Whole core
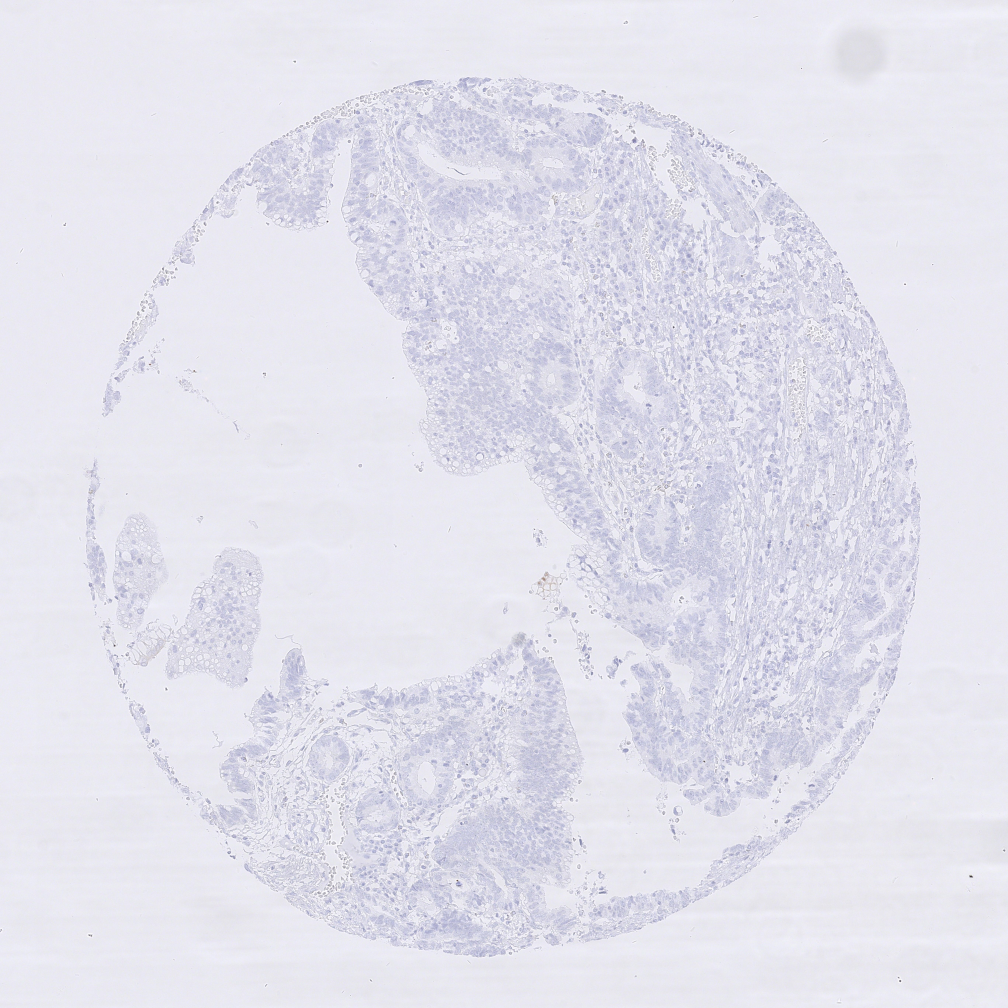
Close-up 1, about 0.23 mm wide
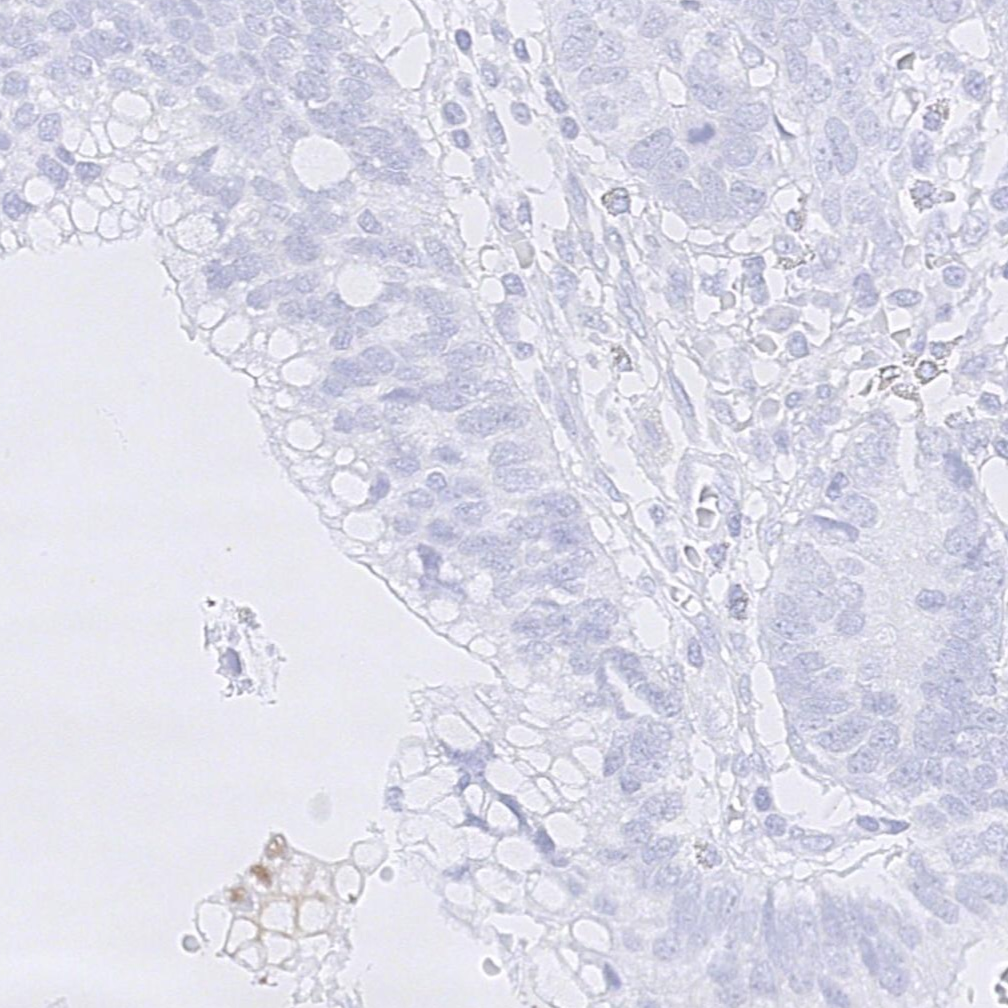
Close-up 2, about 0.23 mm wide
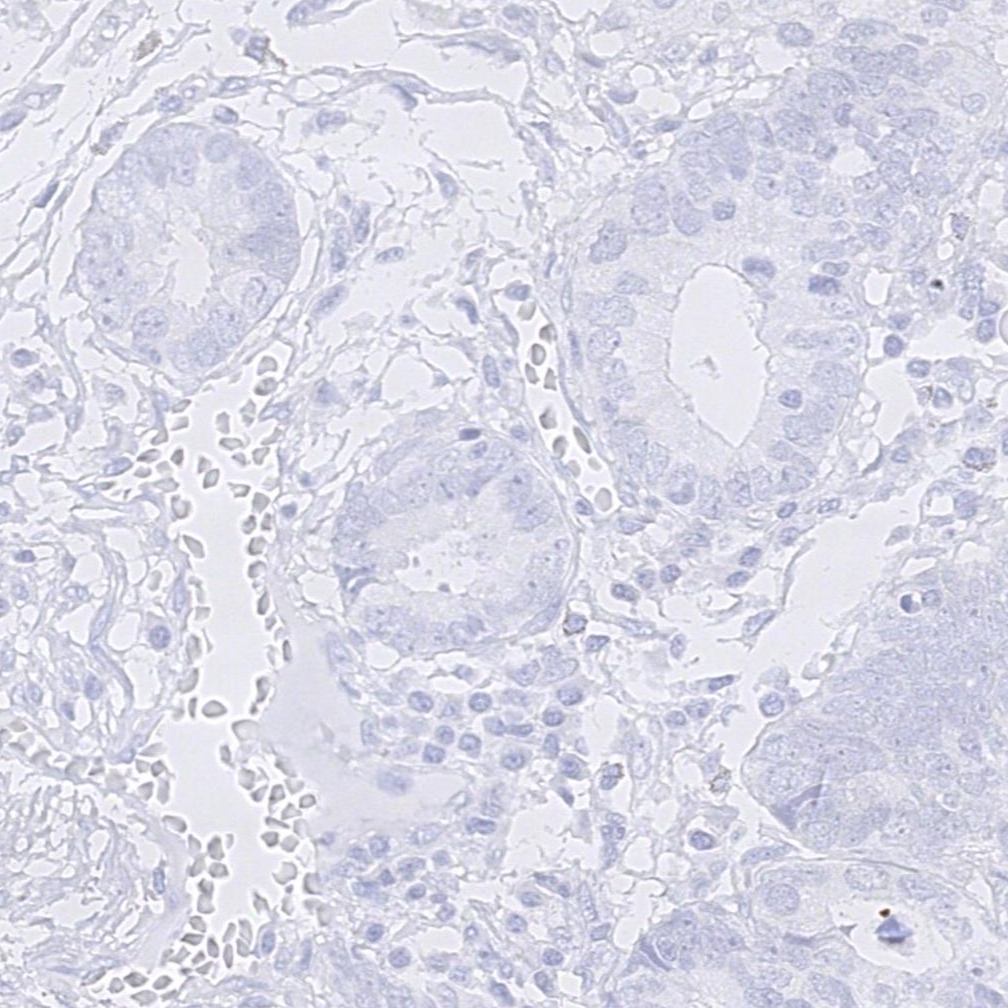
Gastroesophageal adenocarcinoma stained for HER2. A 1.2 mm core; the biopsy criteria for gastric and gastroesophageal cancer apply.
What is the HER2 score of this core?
IHC score 0, defined as no membrane staining, or staining in fewer than 5 tumor cells. The result is negative.